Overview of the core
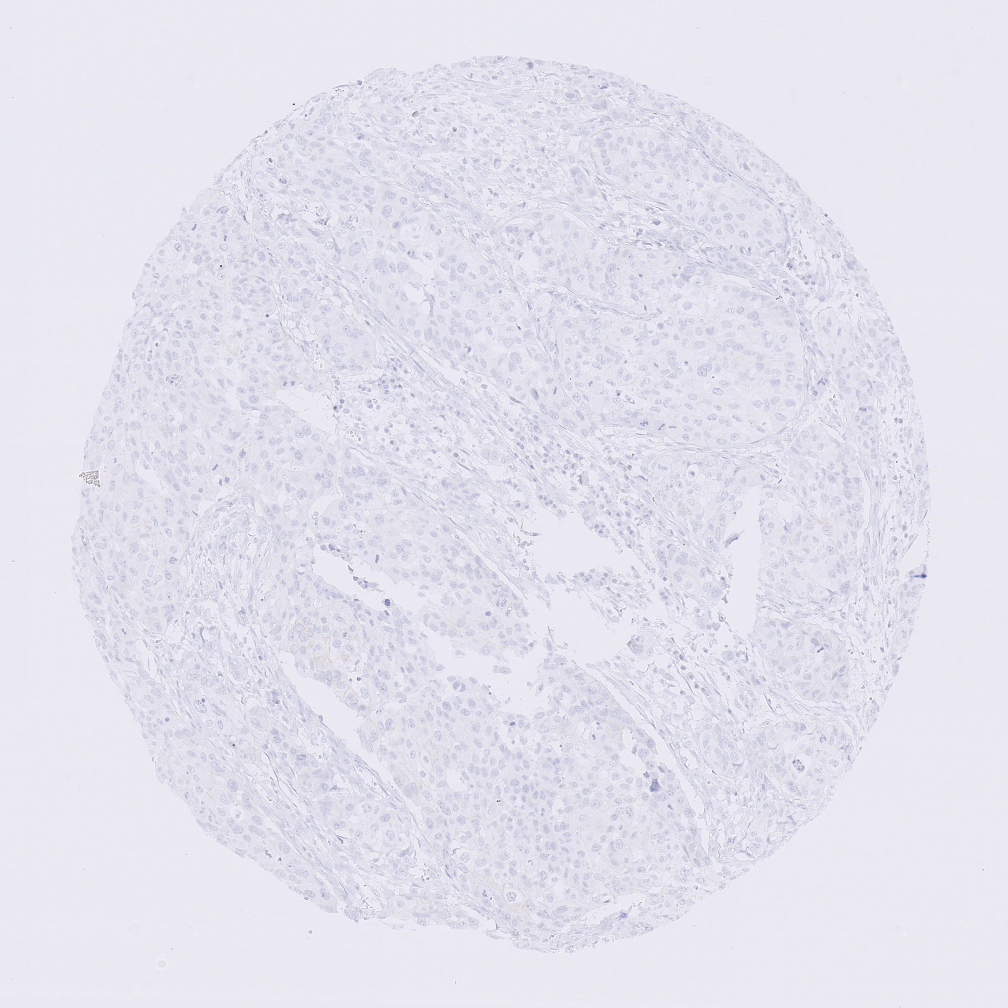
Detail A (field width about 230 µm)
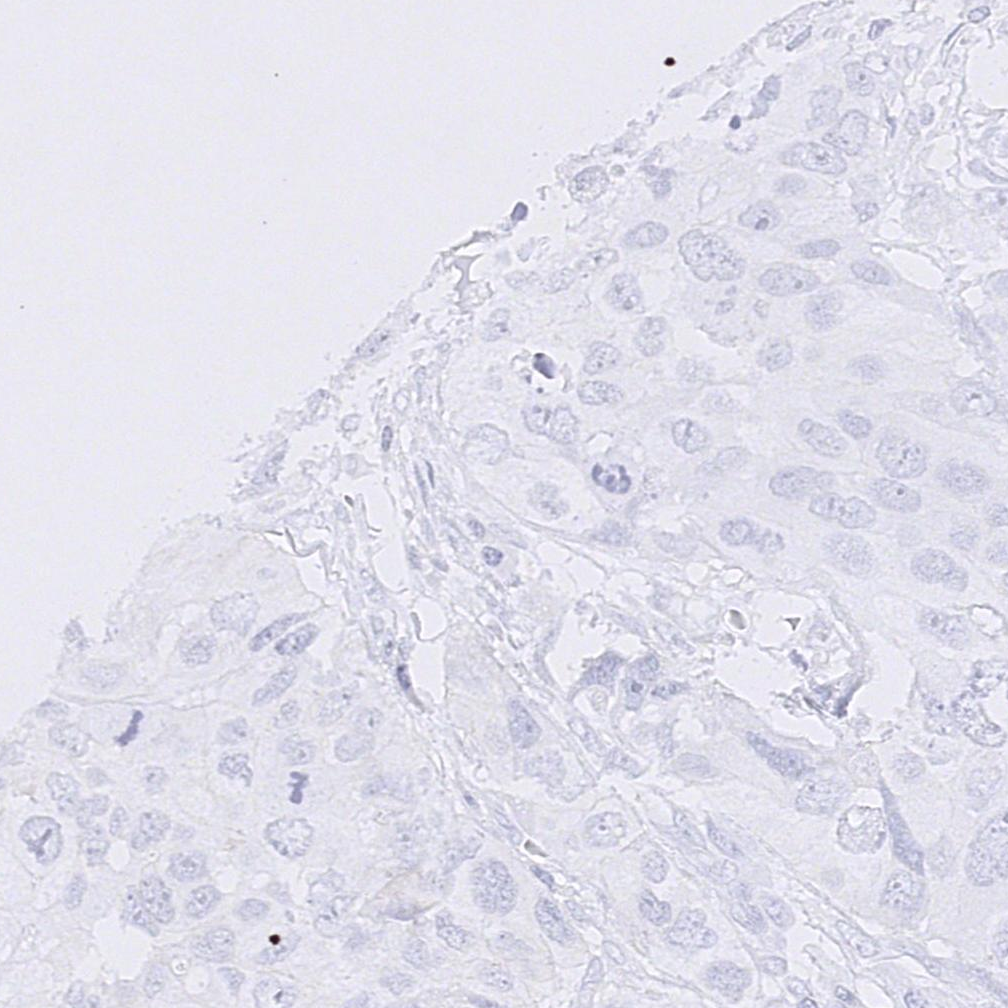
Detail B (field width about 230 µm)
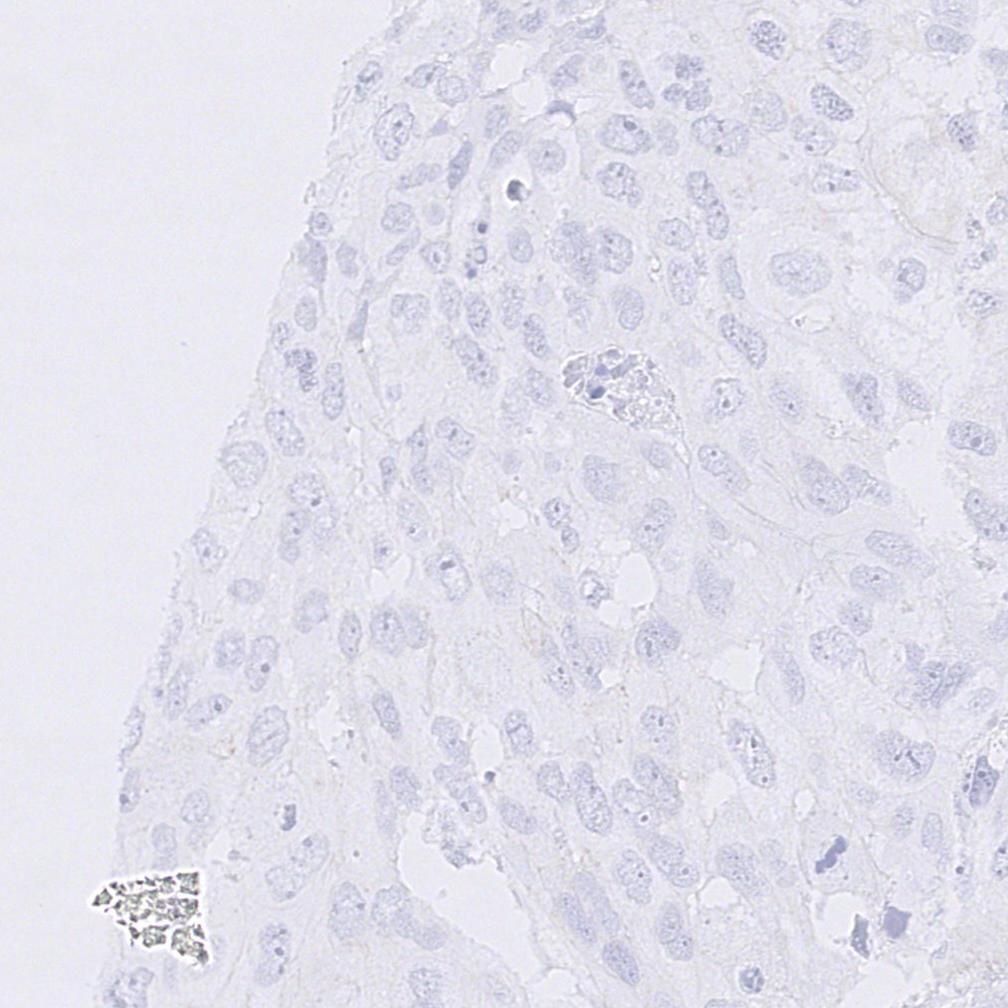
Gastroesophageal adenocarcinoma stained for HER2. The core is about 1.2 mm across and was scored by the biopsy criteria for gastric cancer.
HER2 IHC score: 0
Interpretation: negative